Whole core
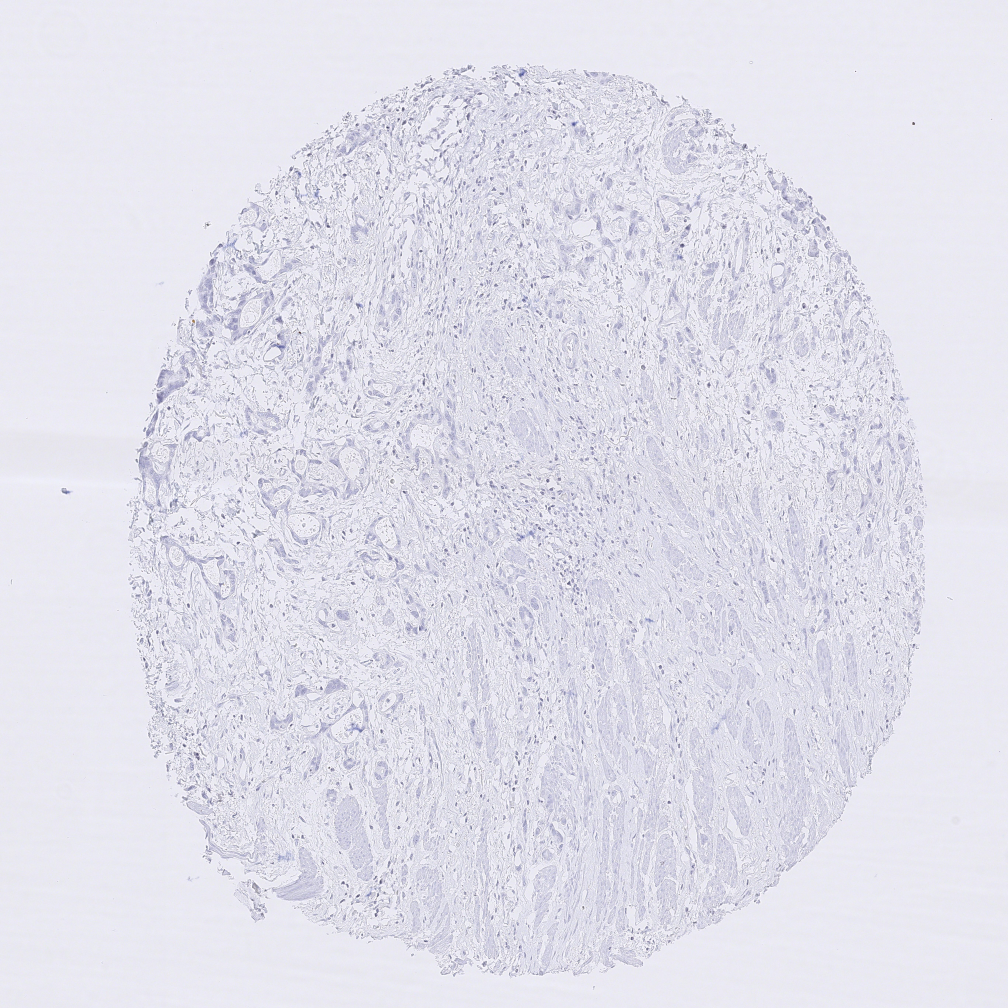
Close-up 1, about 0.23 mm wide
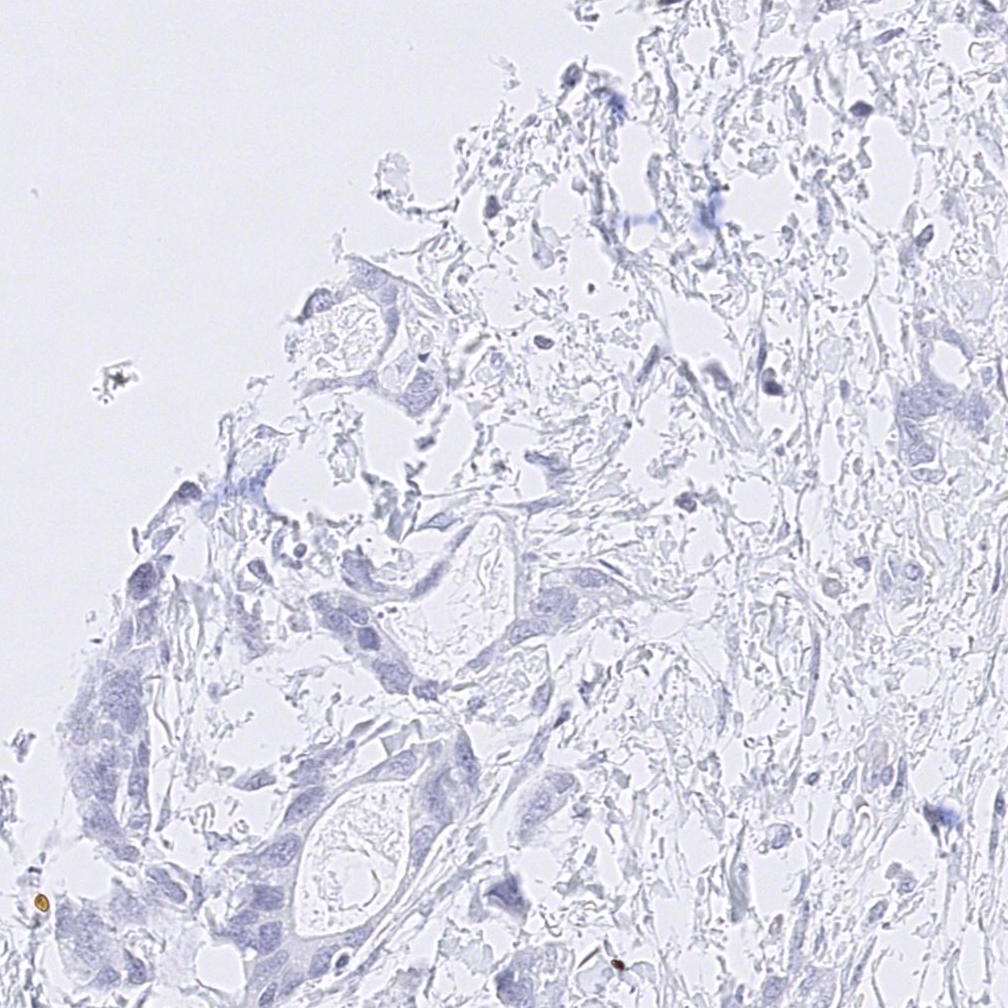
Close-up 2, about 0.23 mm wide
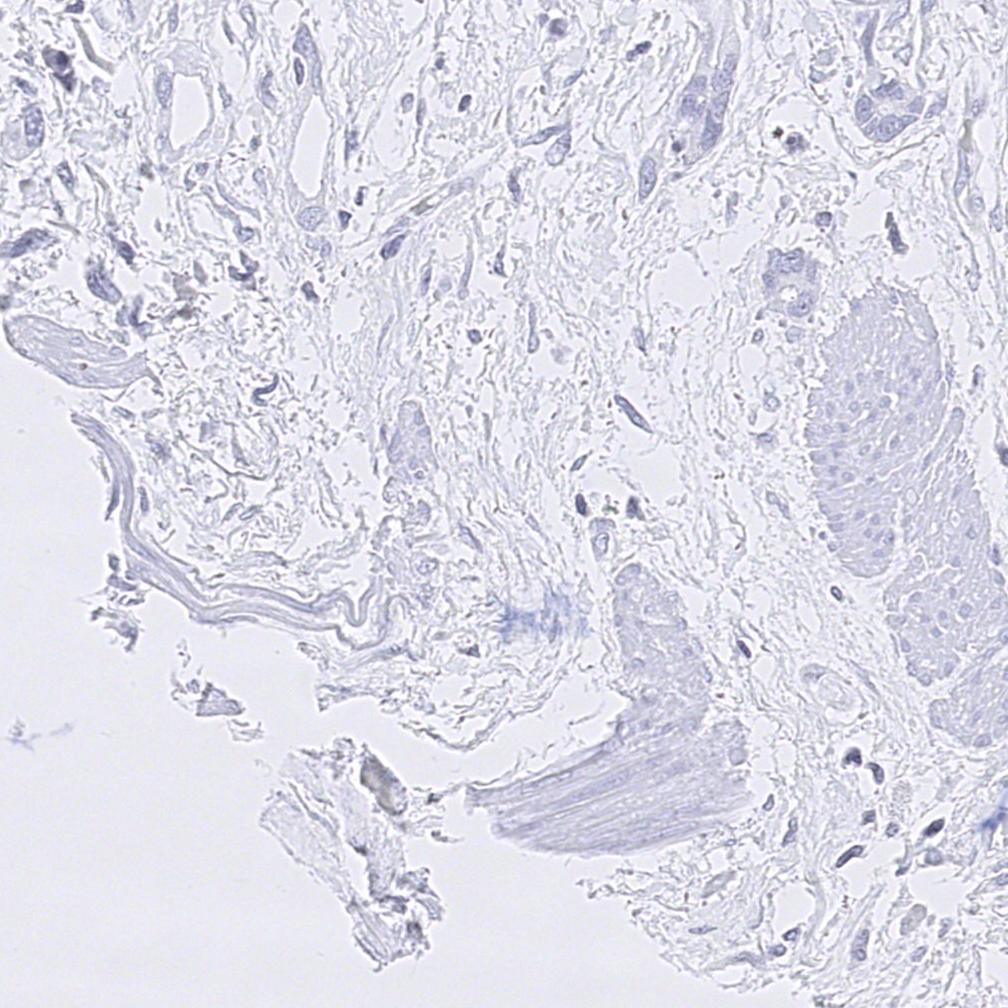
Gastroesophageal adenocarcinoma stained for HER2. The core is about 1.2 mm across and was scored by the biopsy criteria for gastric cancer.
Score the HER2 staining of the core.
IHC score: 0, negative. This score means no membrane staining, or staining in fewer than 5 tumor cells.